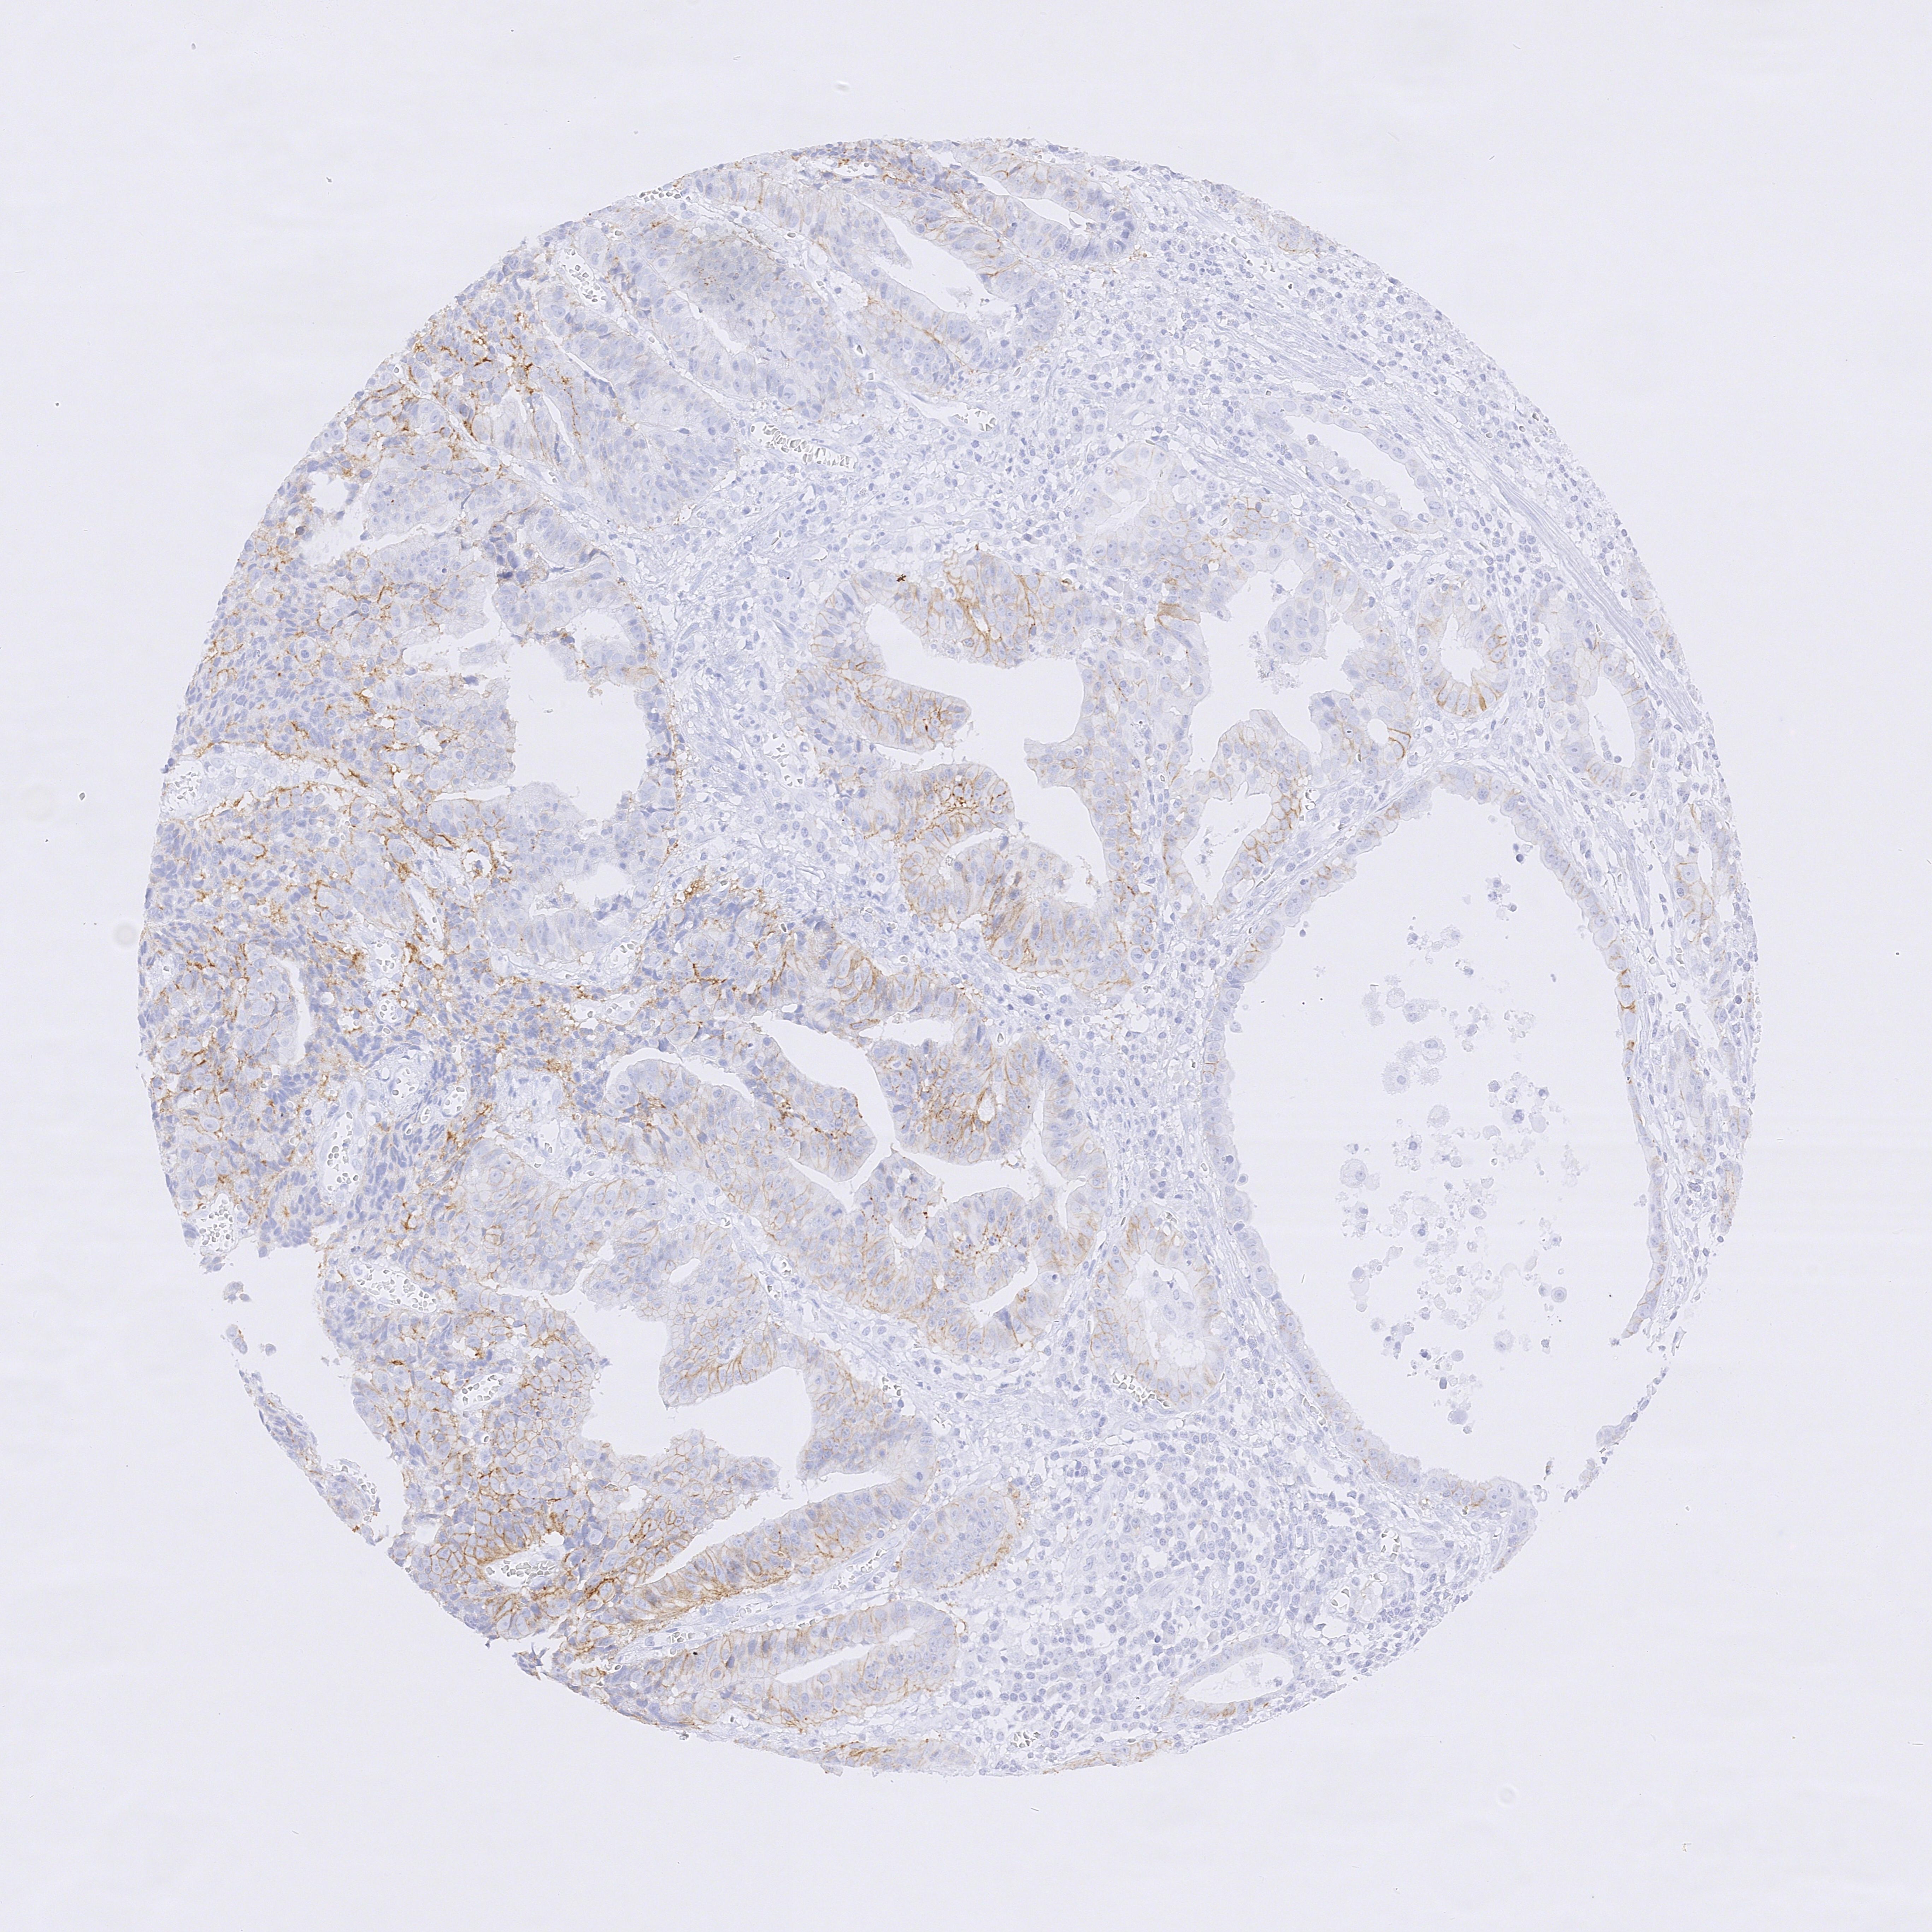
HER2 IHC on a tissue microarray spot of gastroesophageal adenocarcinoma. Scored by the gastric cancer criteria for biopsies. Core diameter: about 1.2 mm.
Score 1+, which is negative.